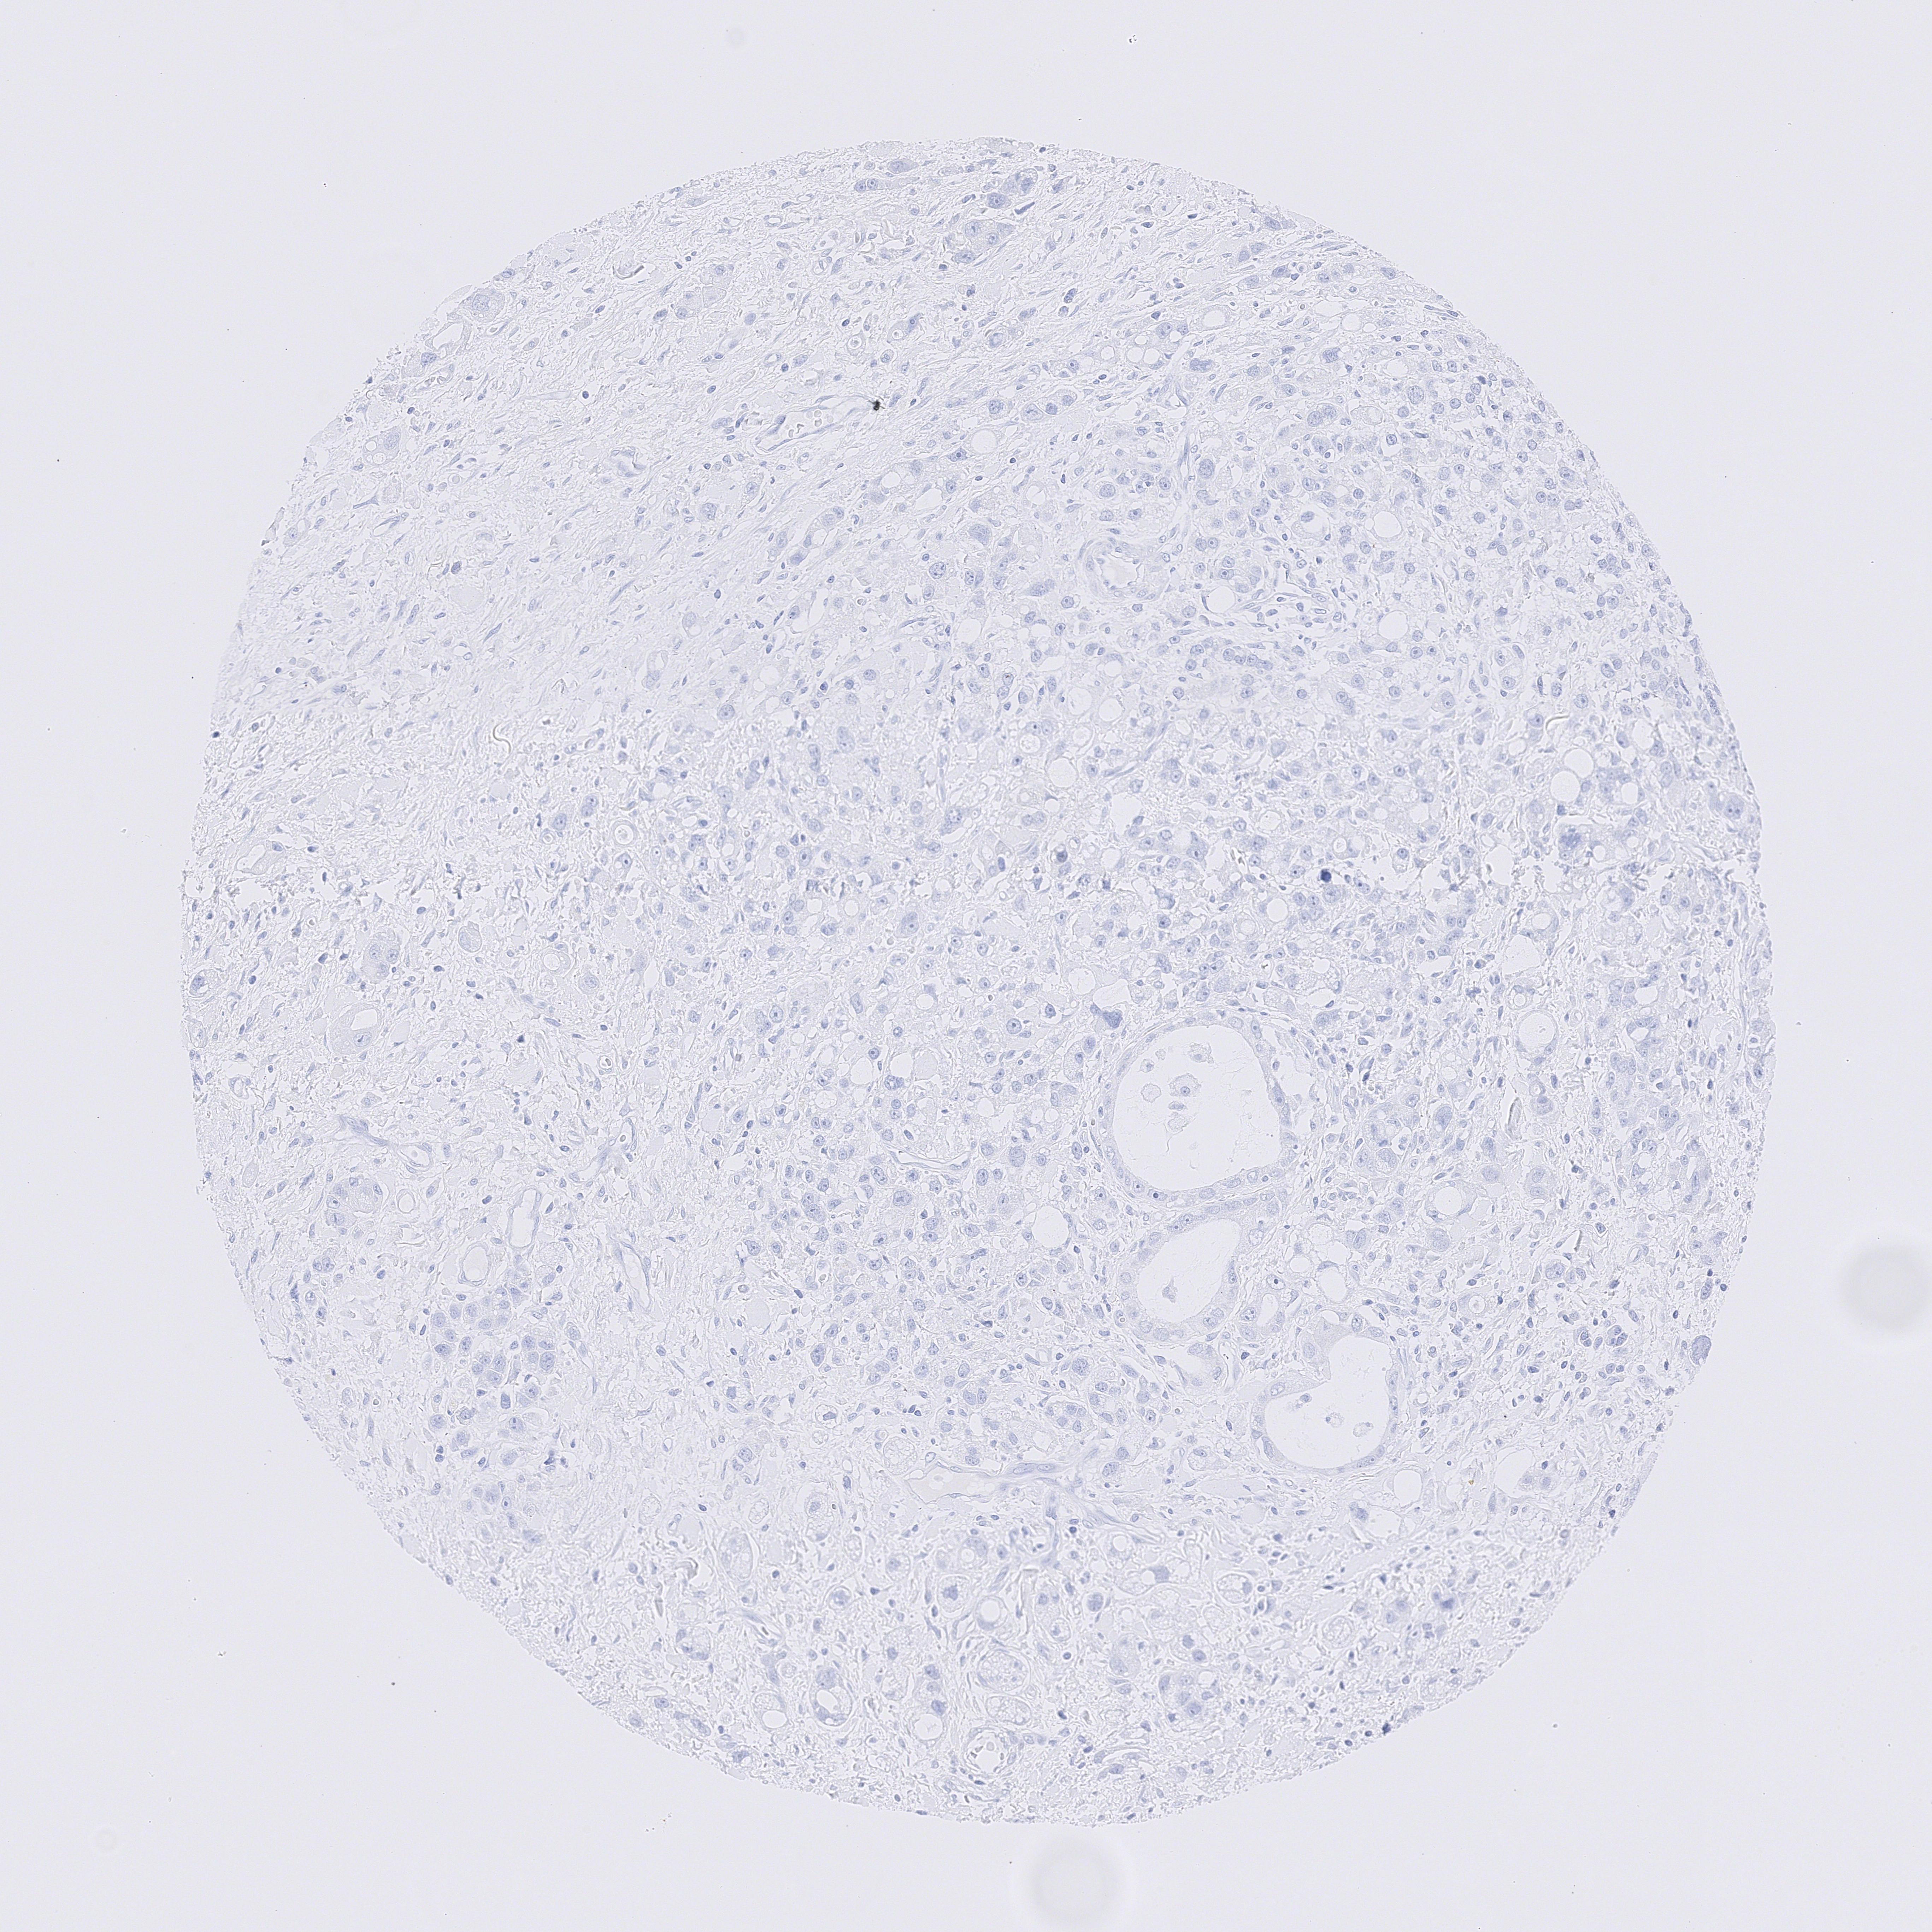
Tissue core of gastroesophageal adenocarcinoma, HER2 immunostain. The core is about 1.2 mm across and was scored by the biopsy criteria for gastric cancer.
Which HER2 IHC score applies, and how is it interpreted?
IHC score 0, defined as no membrane staining, or staining in fewer than 5 tumor cells. The result is negative.